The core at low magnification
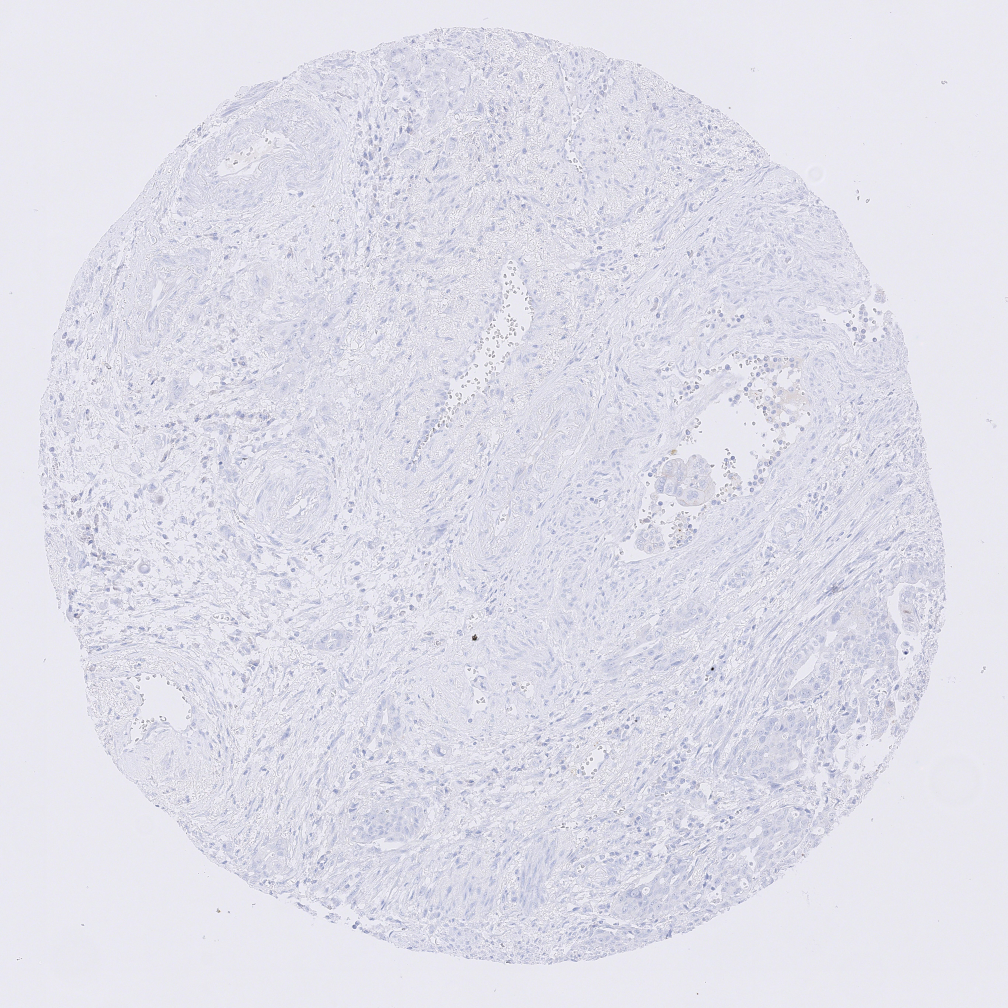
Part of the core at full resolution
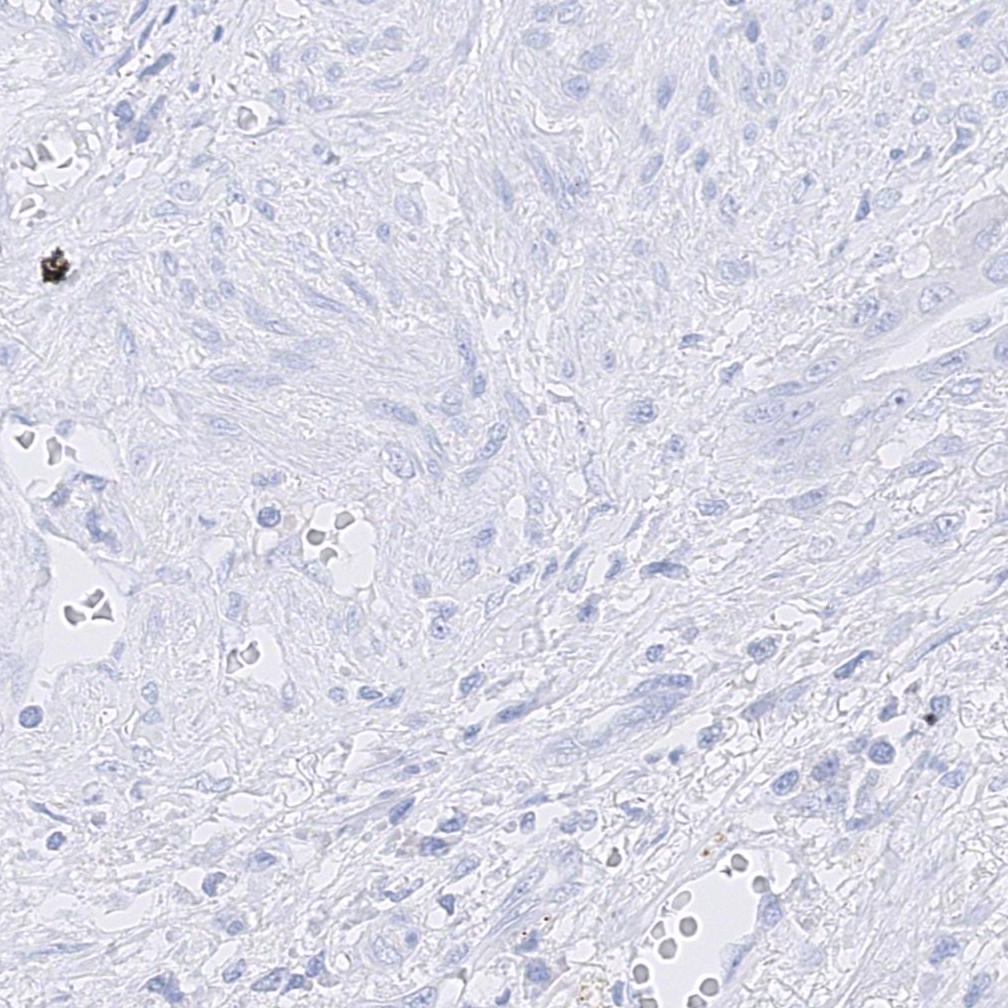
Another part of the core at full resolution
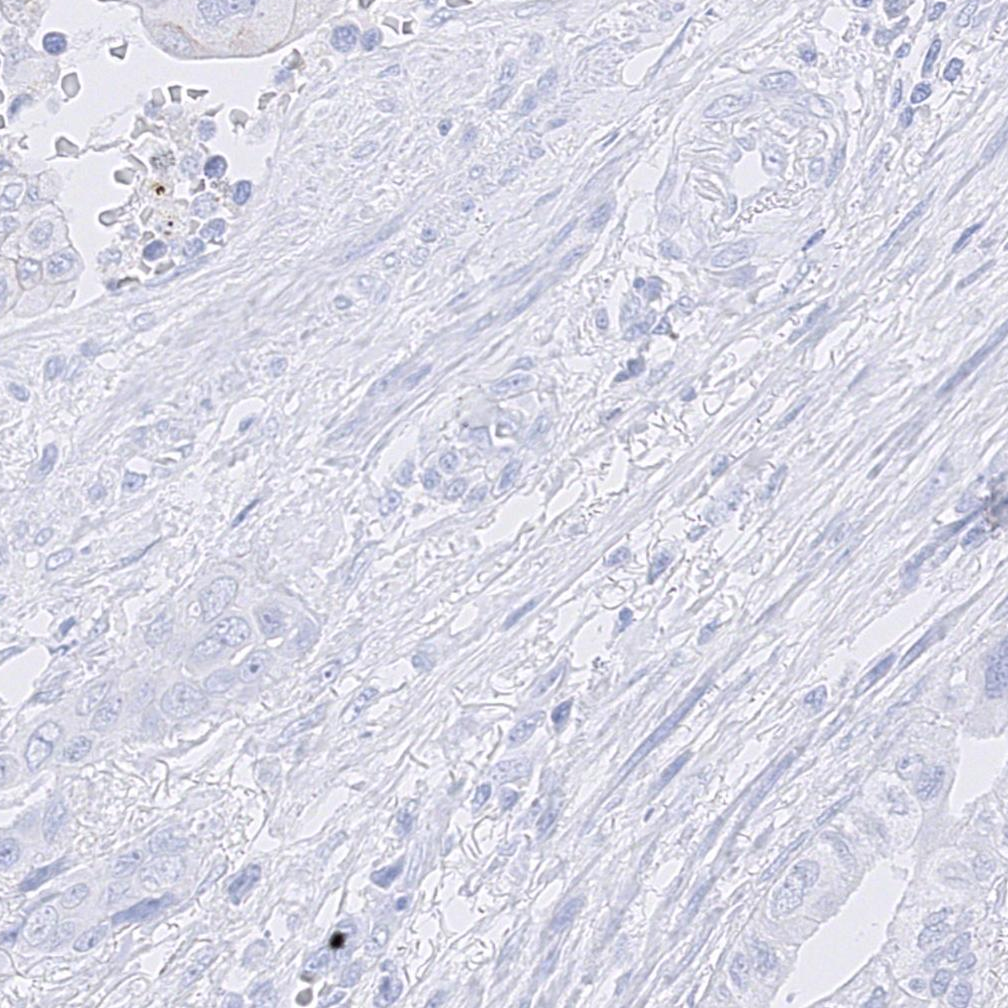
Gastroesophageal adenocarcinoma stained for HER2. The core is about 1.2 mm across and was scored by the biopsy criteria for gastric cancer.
{"her2_score": "0", "interpretation": "negative"}